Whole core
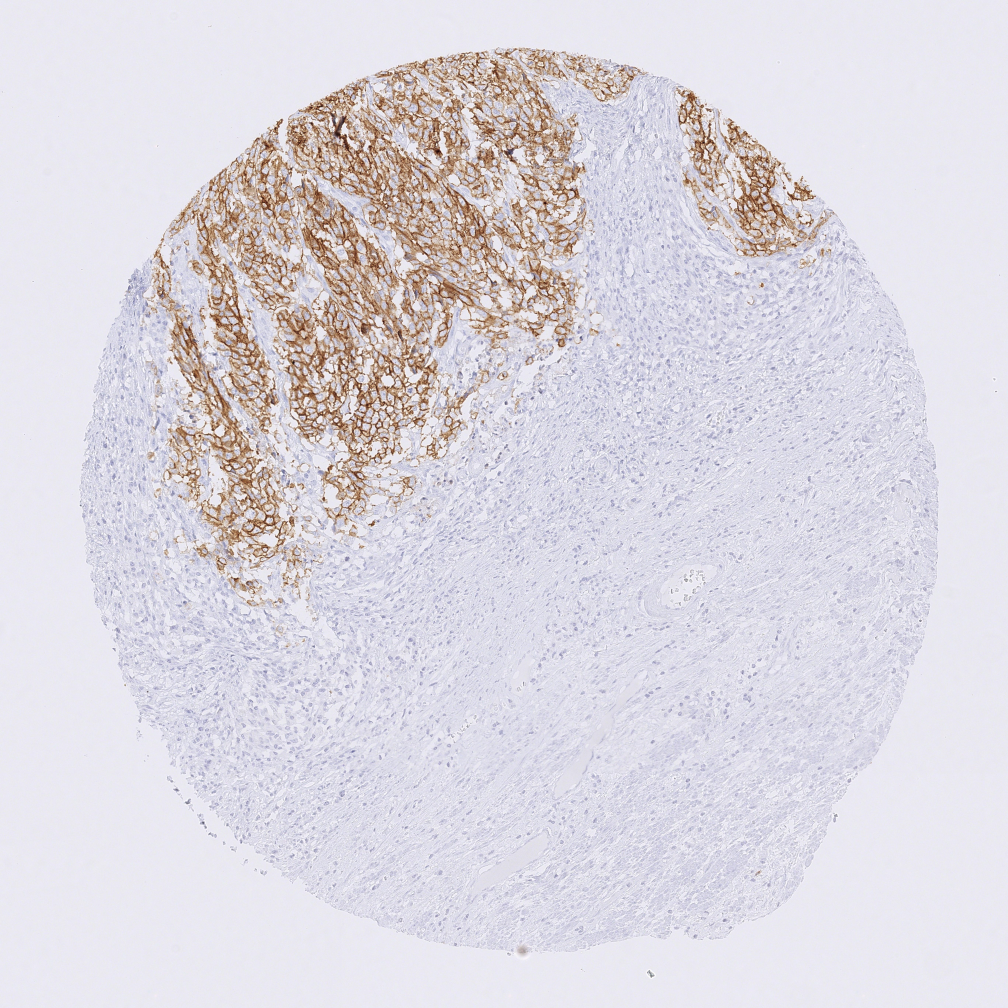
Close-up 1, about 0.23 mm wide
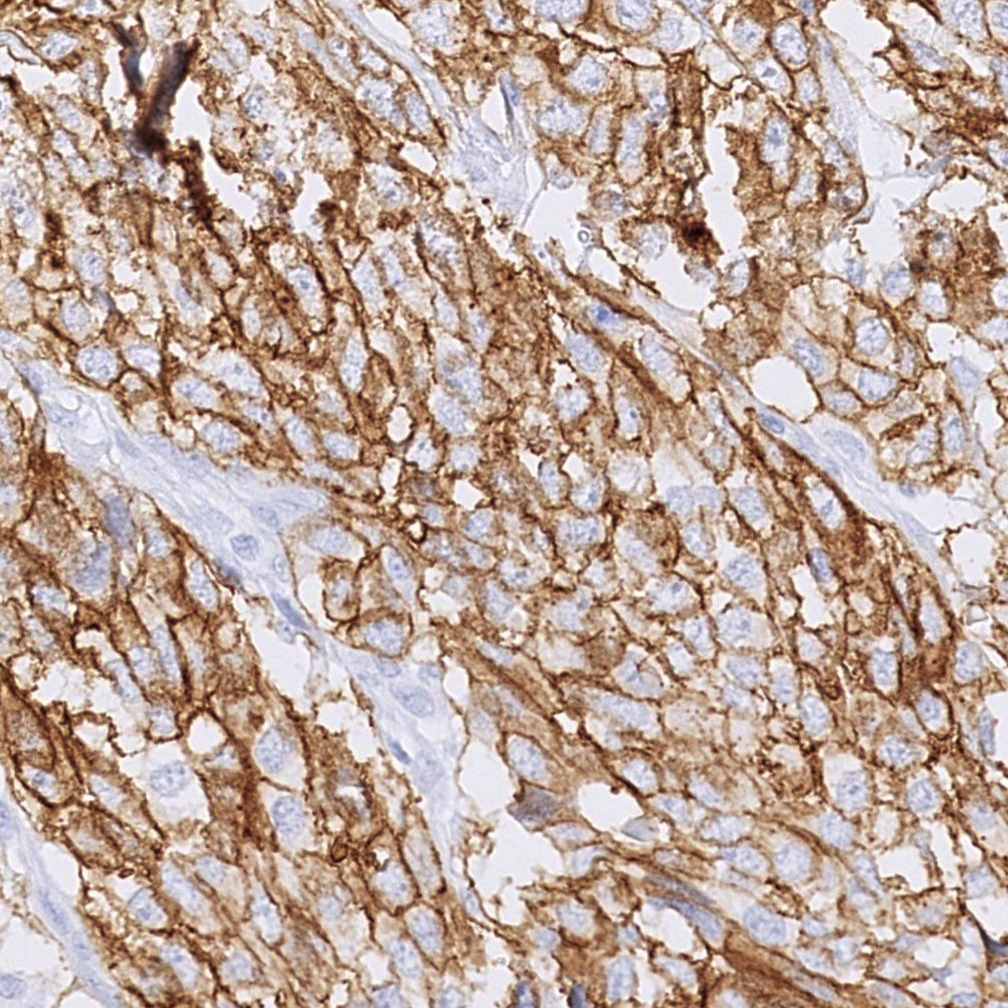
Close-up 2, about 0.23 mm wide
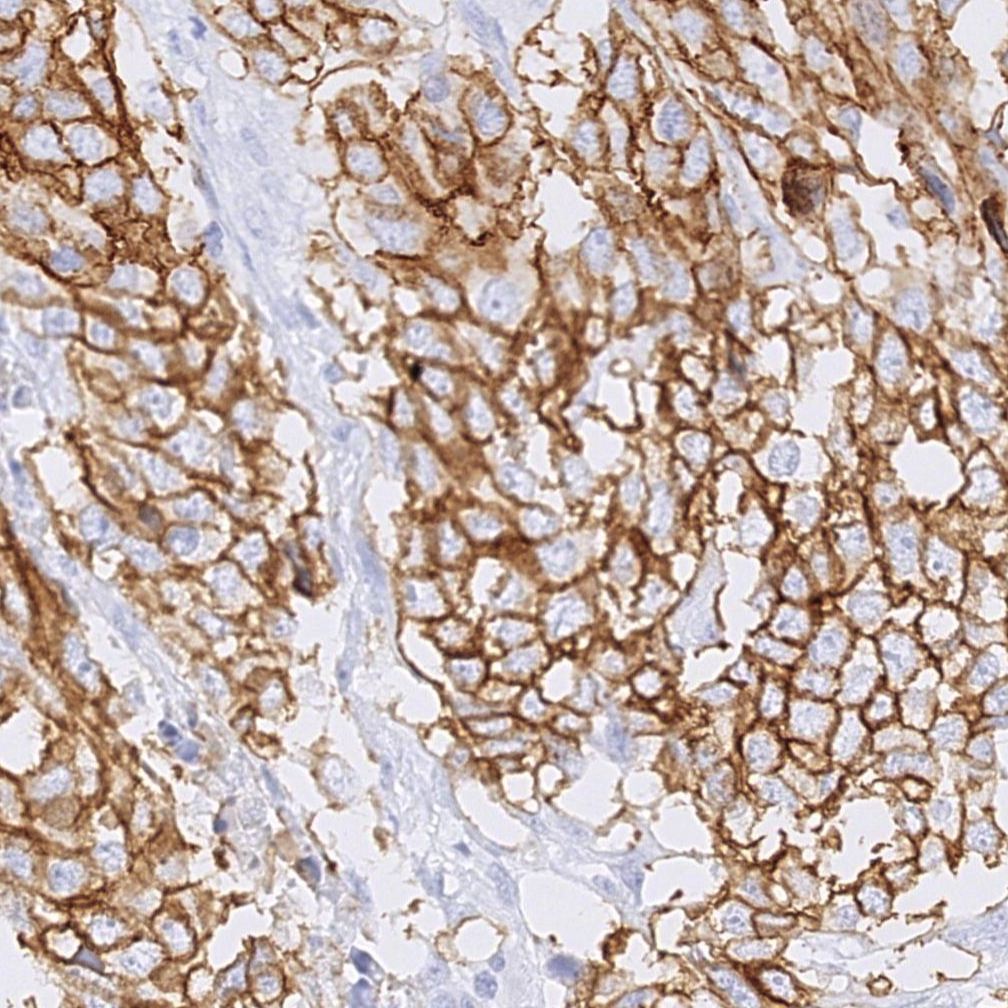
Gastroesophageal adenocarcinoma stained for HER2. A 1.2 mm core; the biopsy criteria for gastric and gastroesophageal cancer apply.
Positive for HER2 by immunohistochemistry (score 3+).